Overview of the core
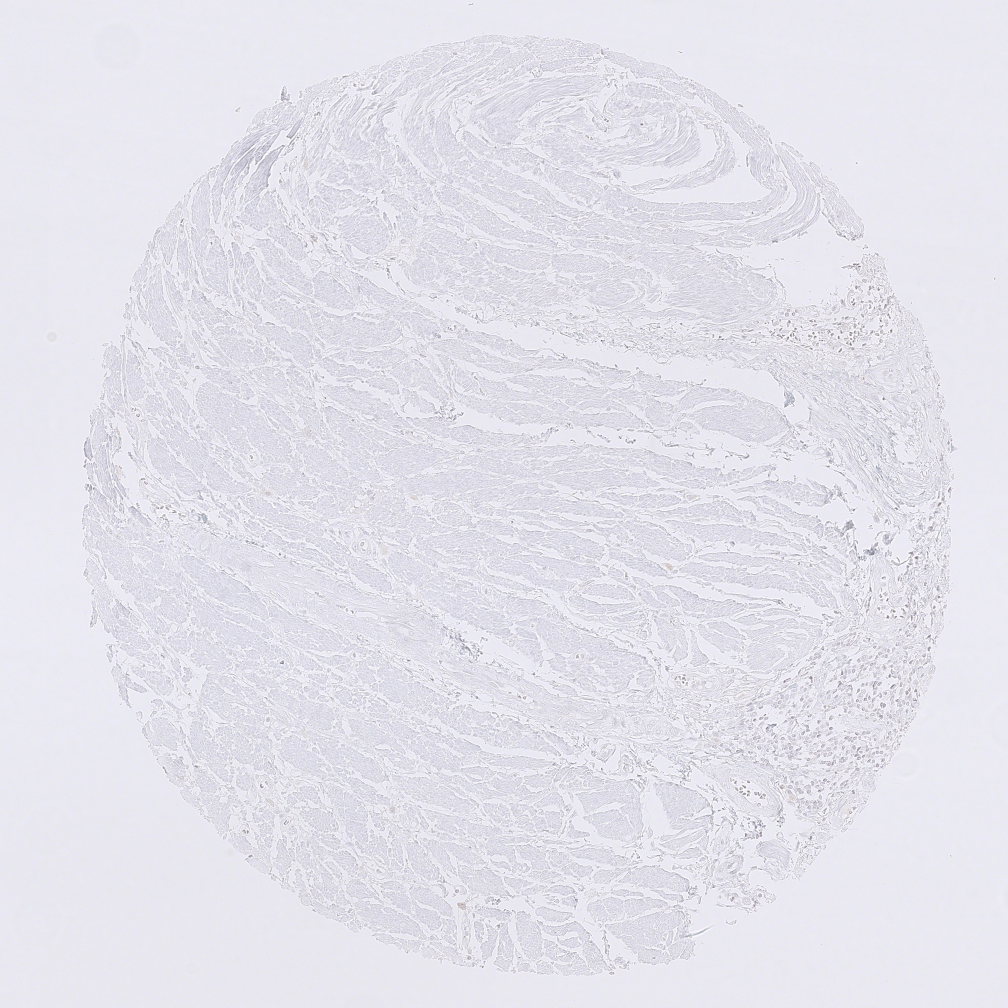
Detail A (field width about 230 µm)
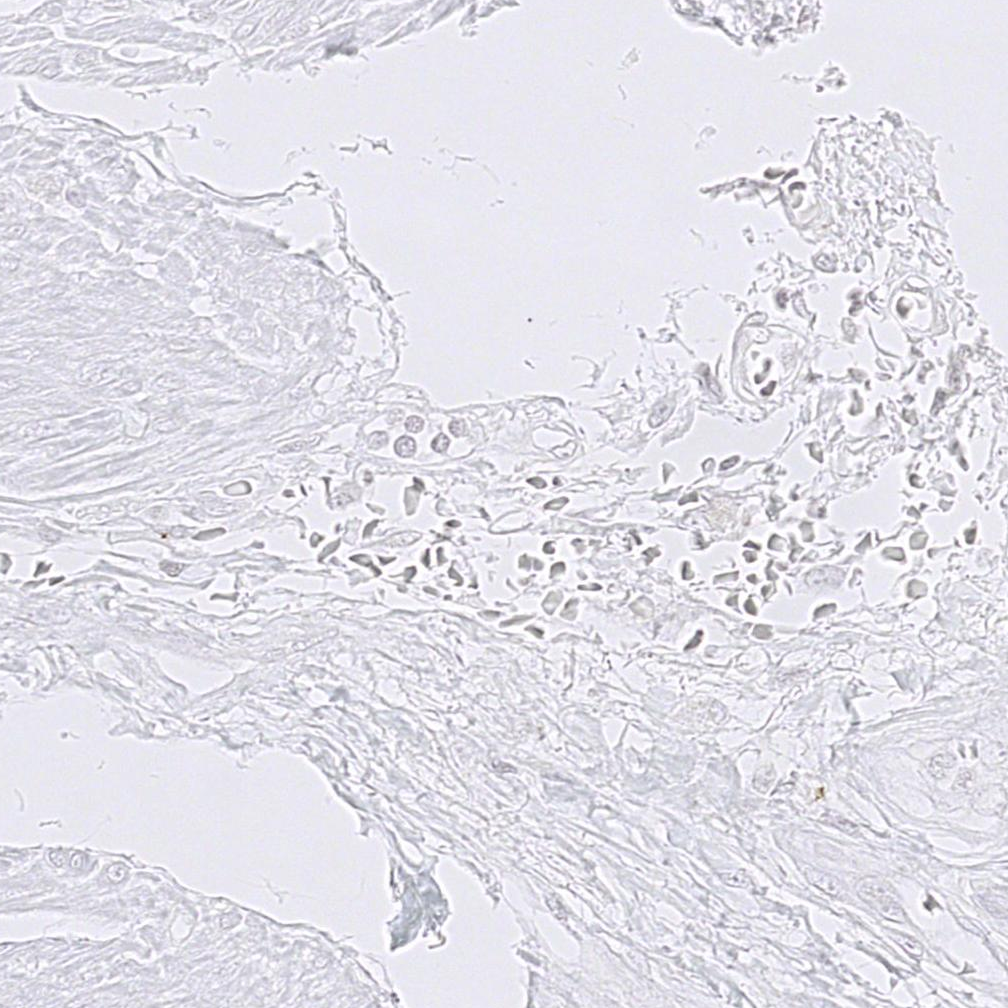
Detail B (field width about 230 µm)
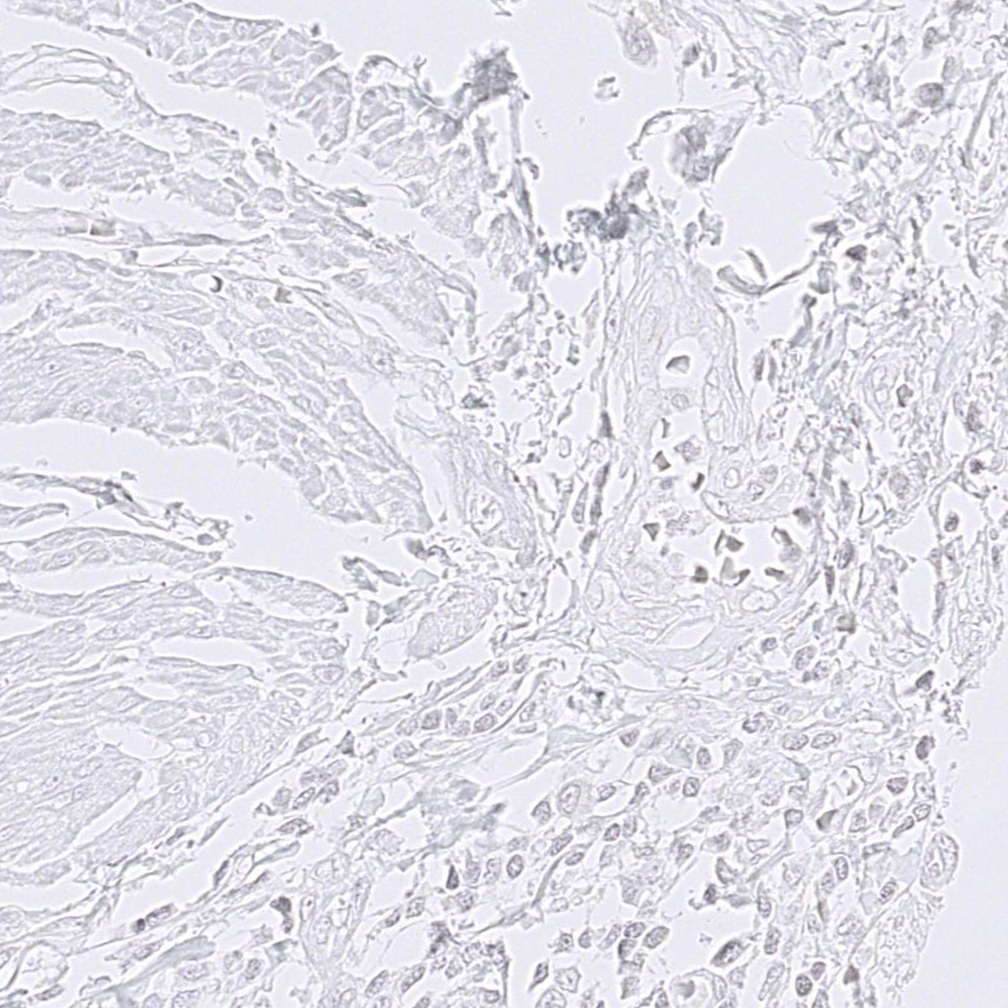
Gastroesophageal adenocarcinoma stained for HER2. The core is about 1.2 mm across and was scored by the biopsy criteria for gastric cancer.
Score 0, which is negative.